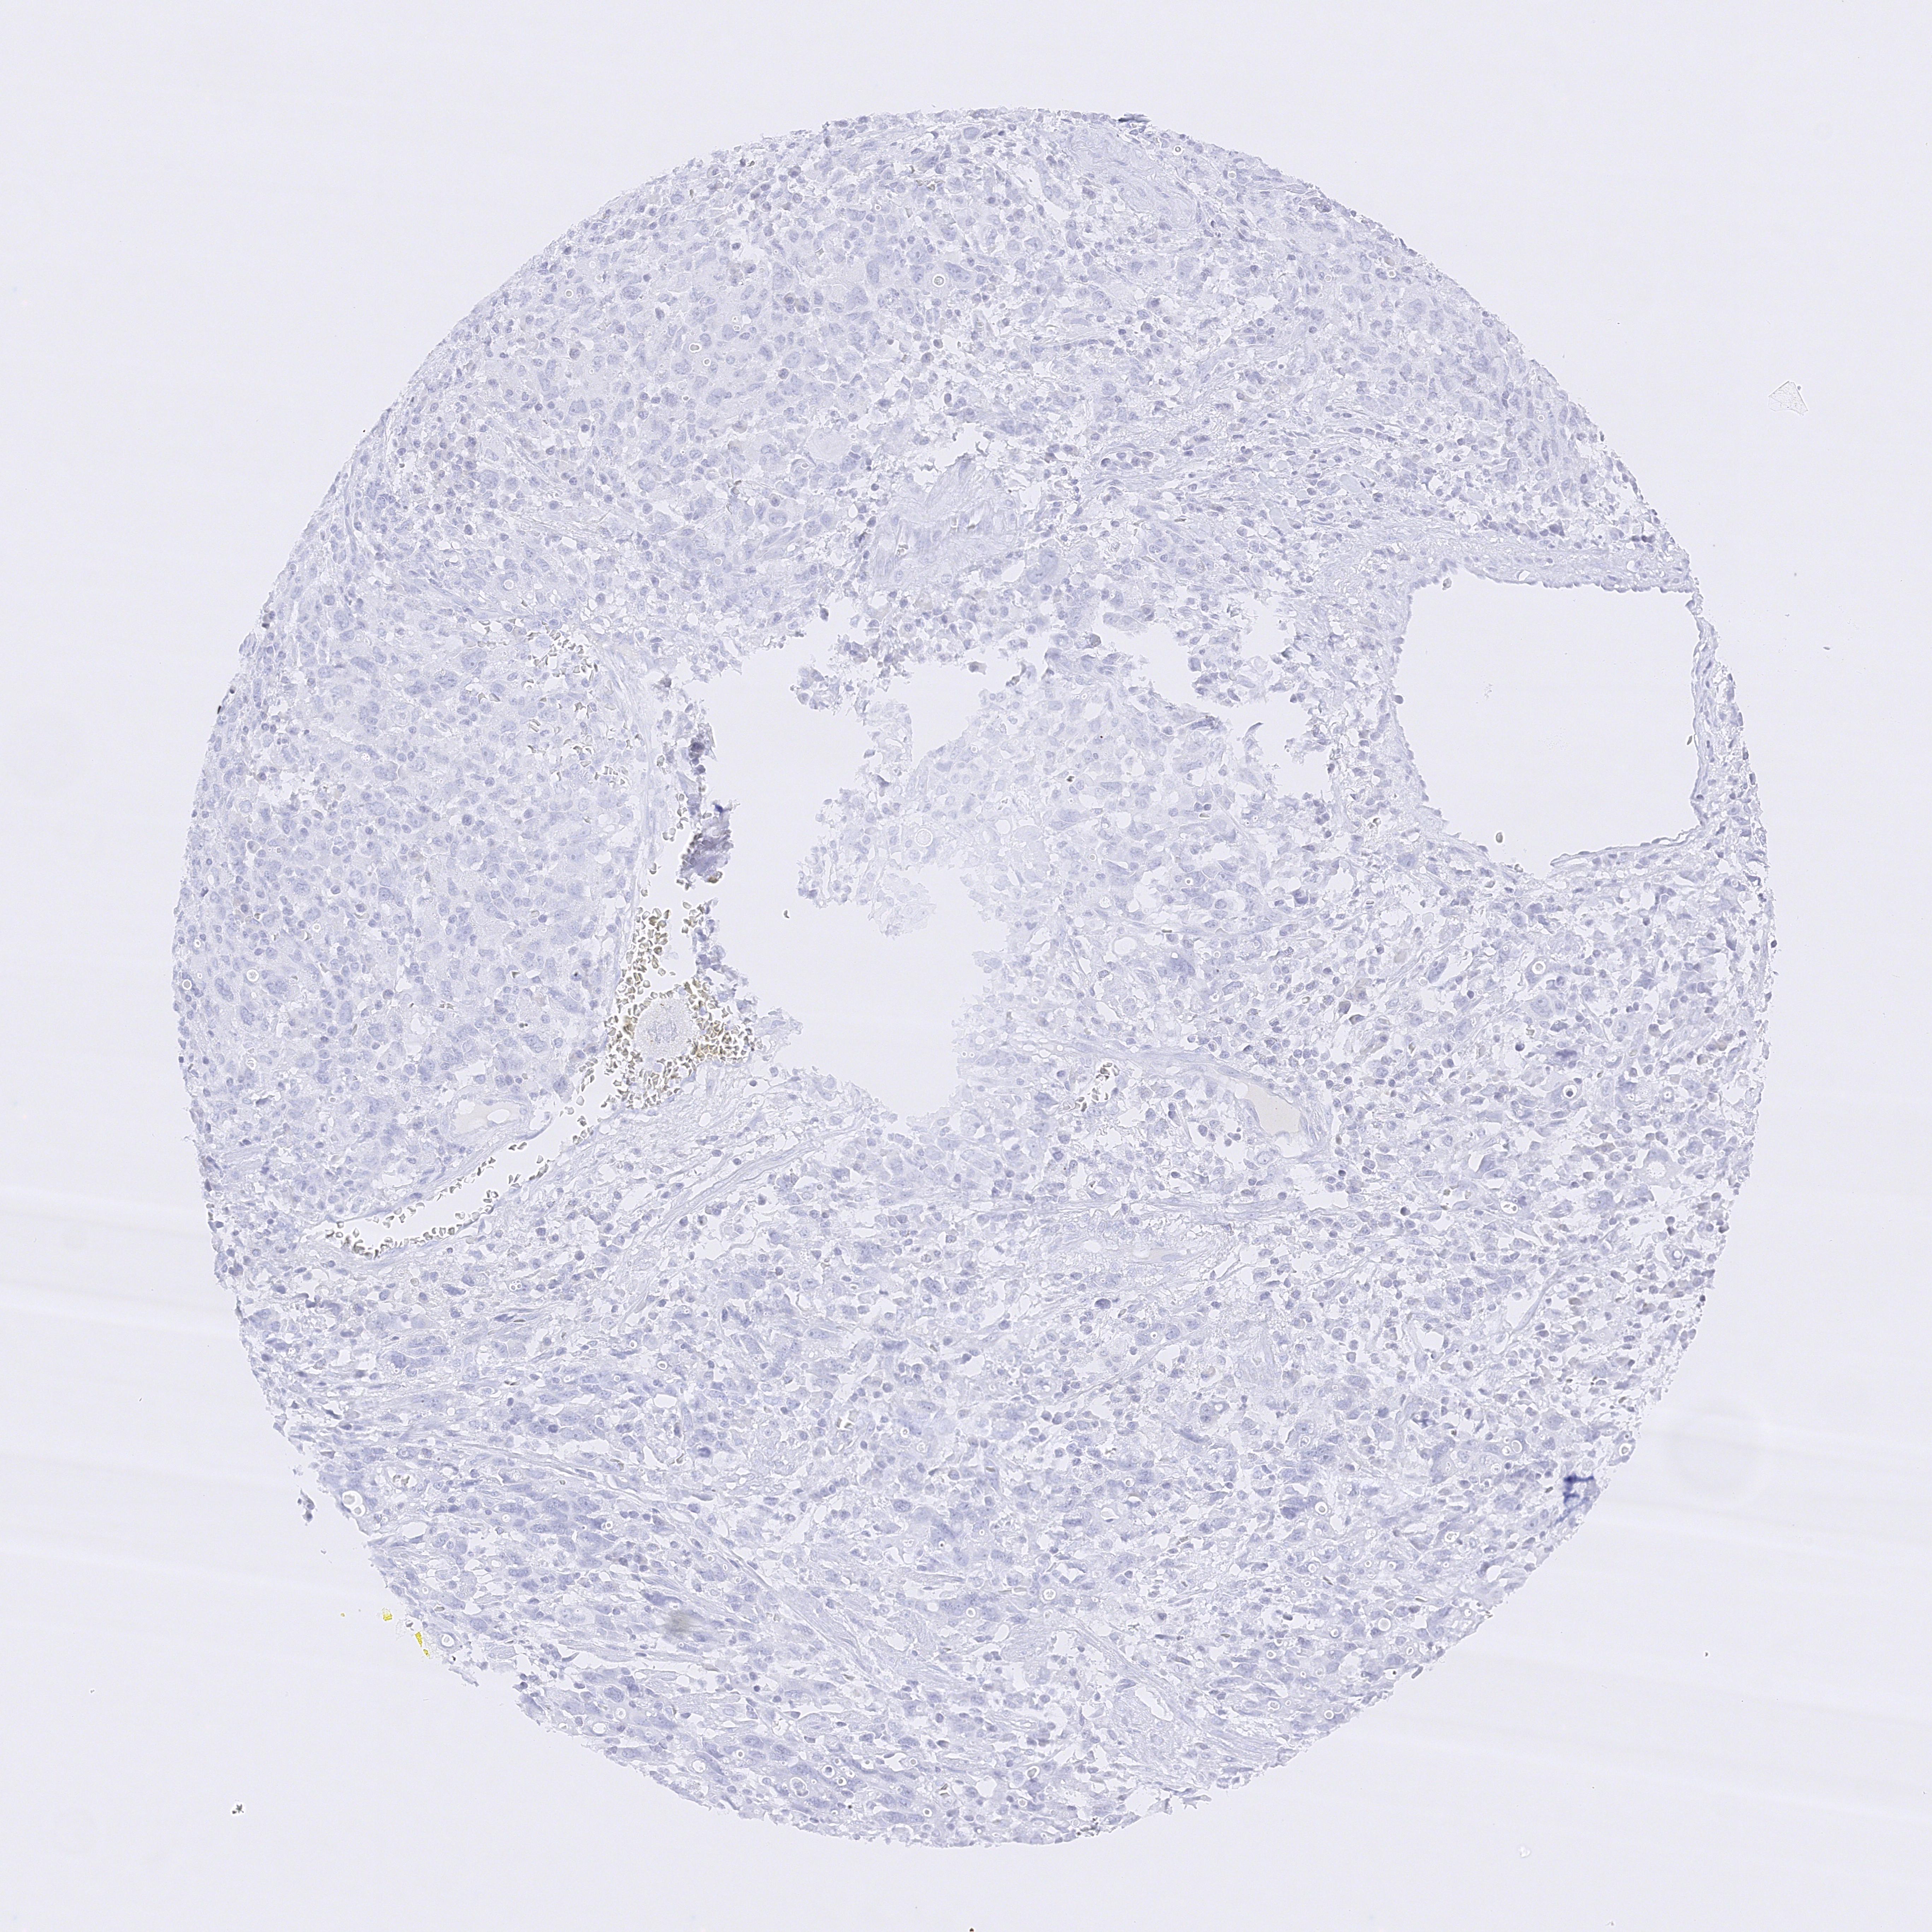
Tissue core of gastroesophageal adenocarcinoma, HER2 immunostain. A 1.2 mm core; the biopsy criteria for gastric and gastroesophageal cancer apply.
HER2 IHC score 0, defined as no group of 5 or more tumor cells with membrane staining. The result is negative.